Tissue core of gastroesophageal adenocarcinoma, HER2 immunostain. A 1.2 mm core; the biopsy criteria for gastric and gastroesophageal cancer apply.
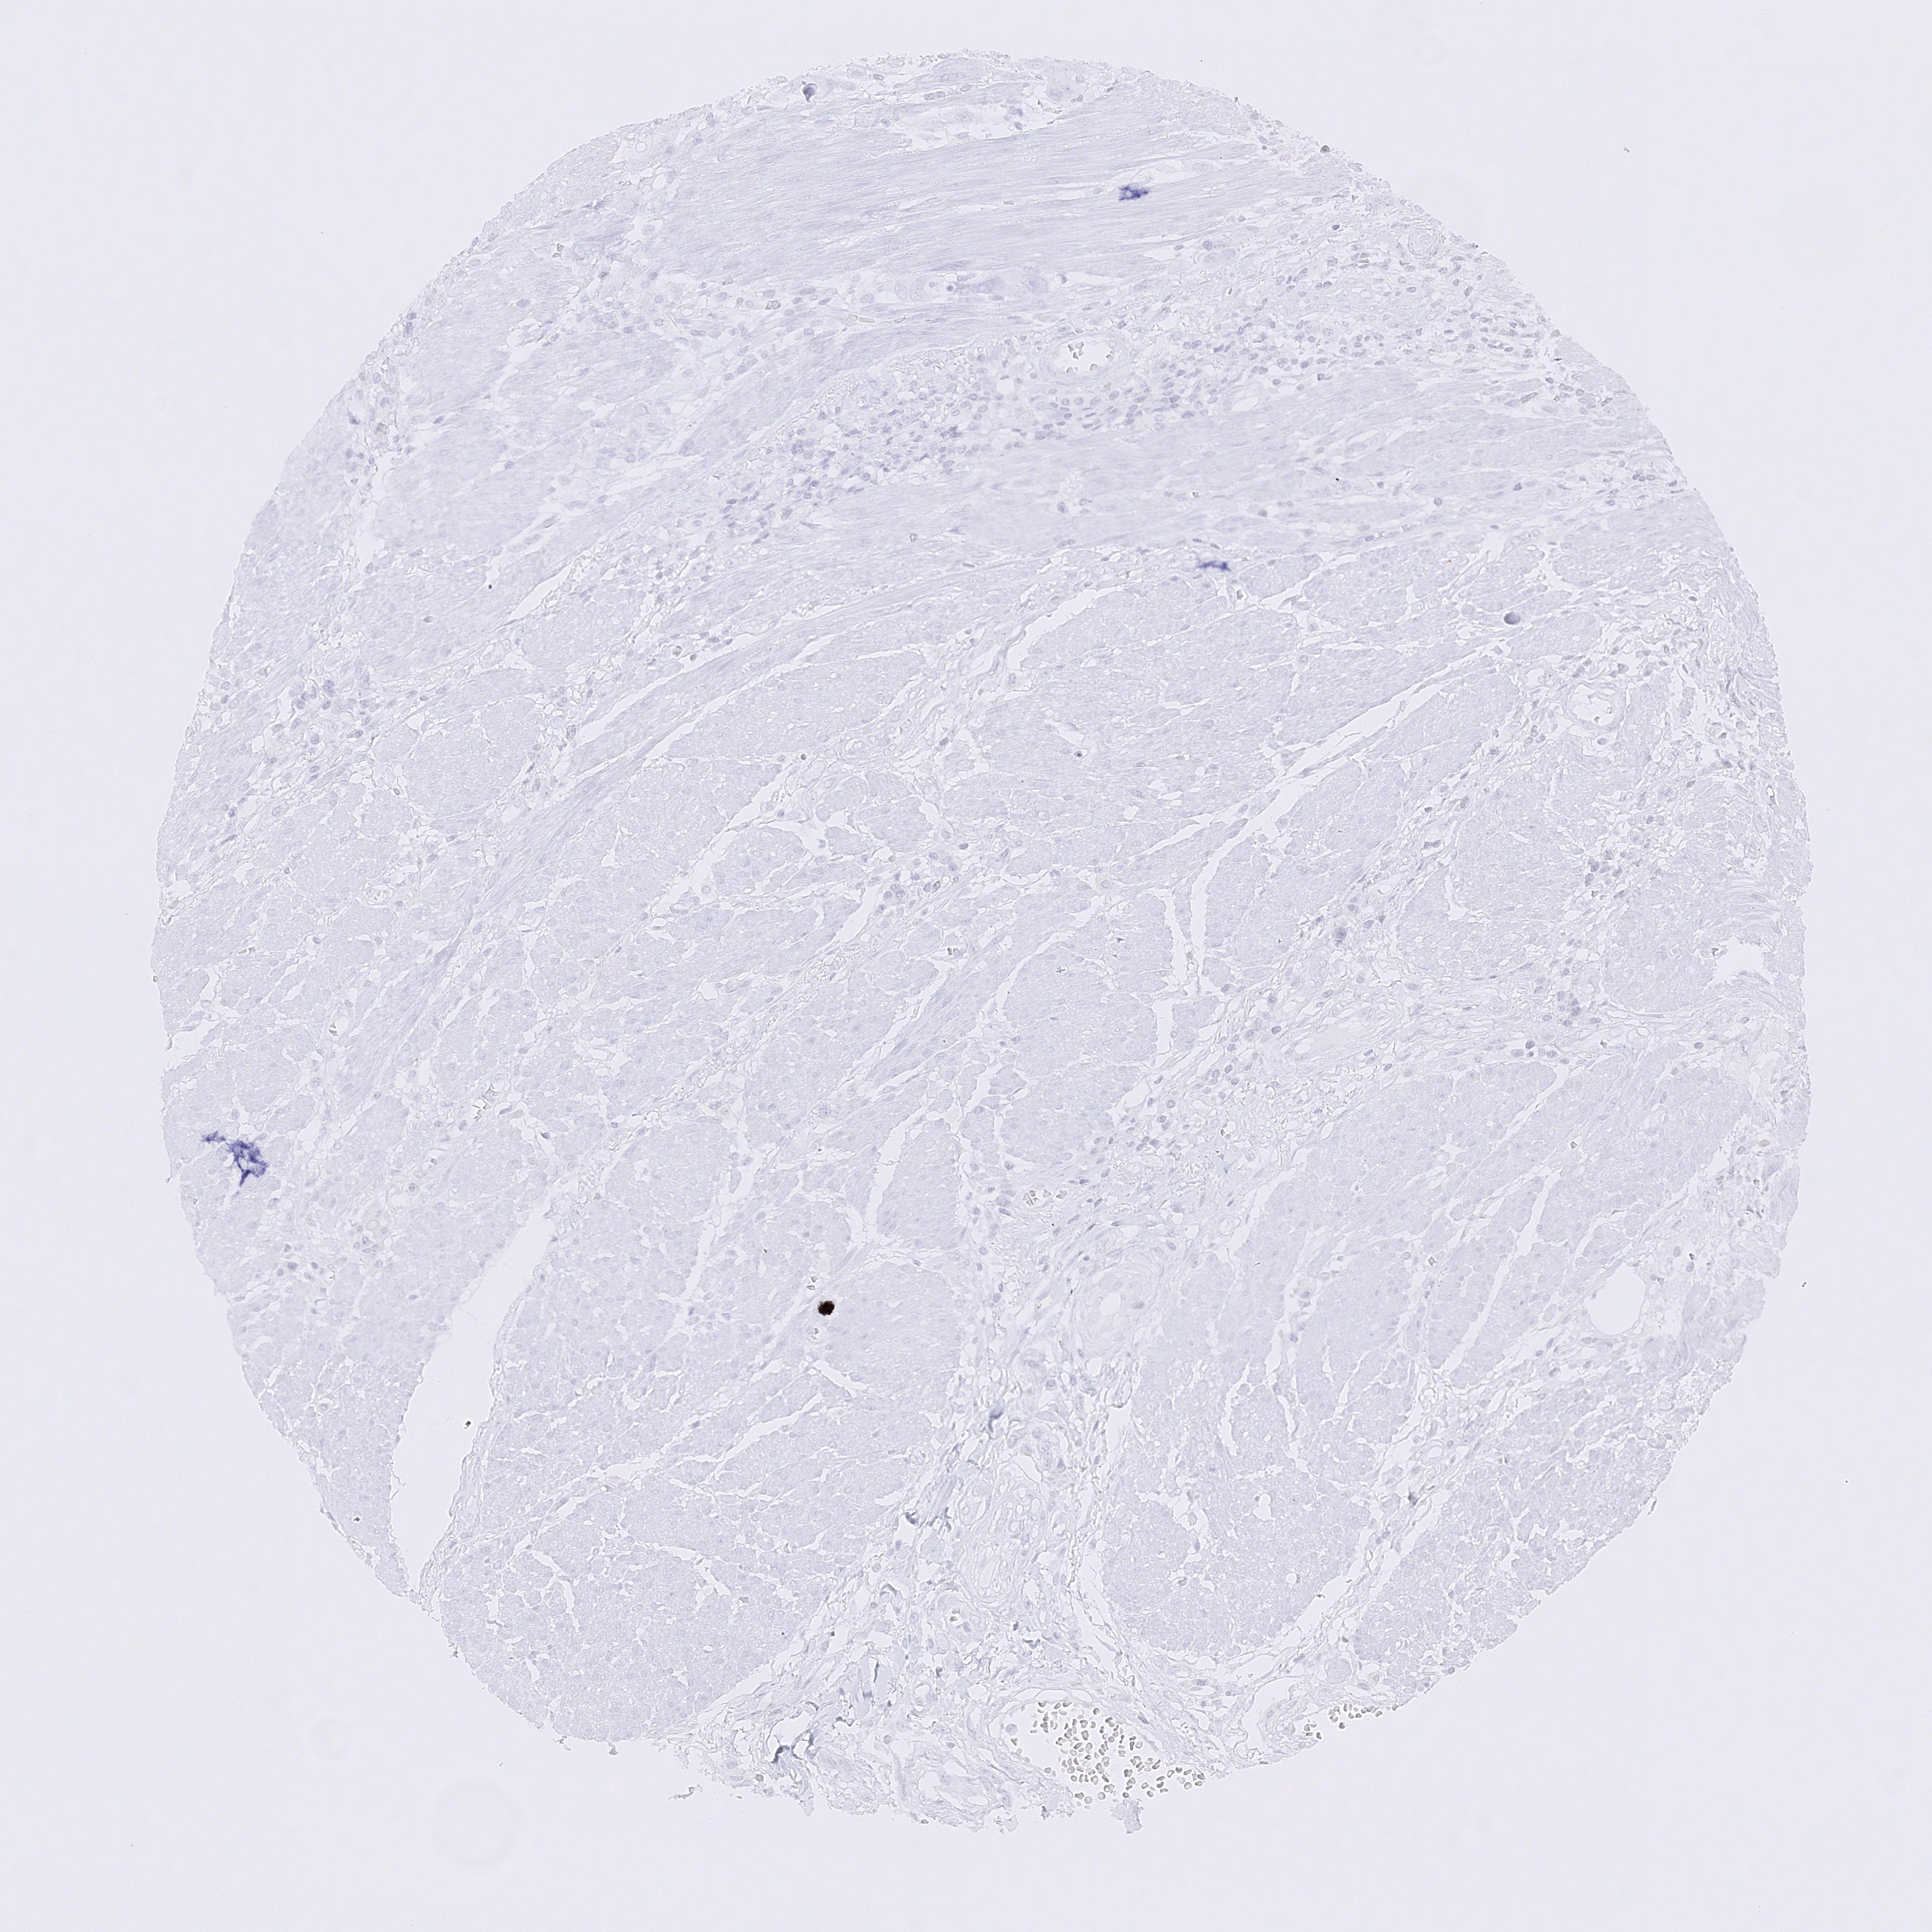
{"her2_ihc_score": "0", "interpretation": "negative"}